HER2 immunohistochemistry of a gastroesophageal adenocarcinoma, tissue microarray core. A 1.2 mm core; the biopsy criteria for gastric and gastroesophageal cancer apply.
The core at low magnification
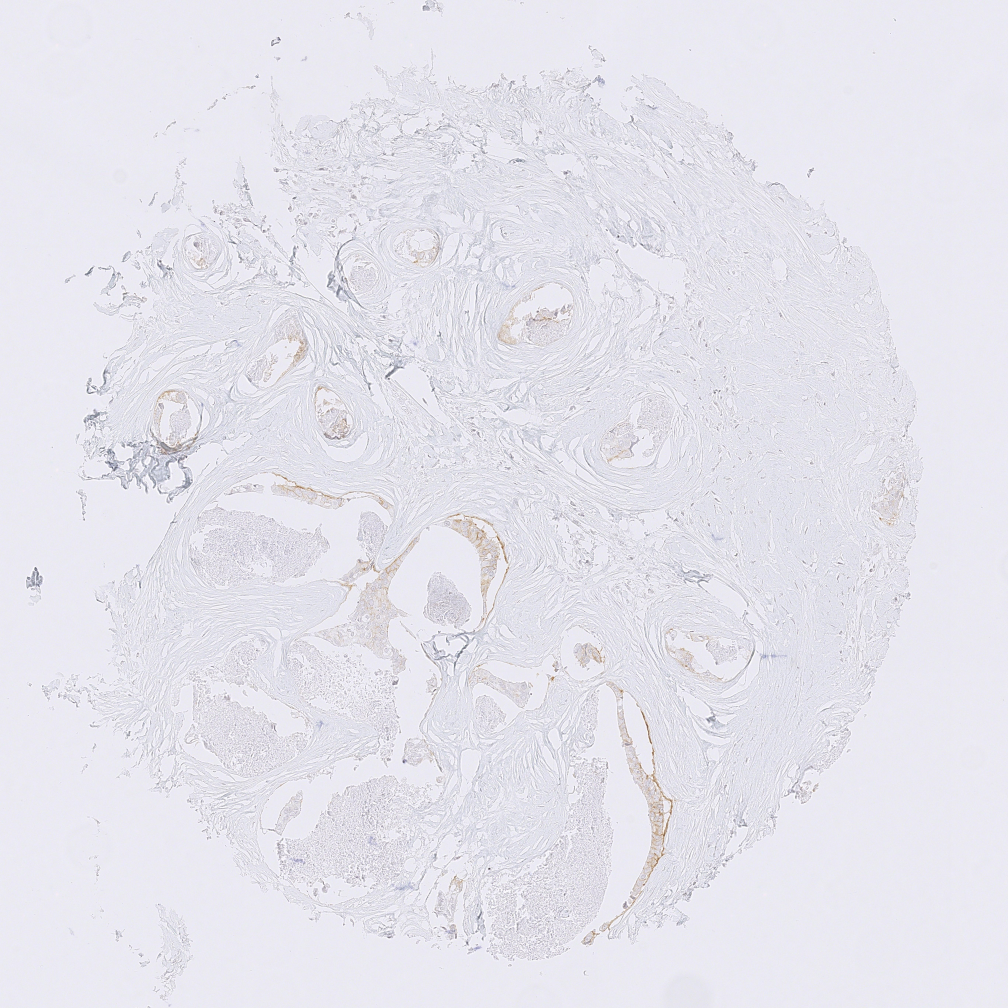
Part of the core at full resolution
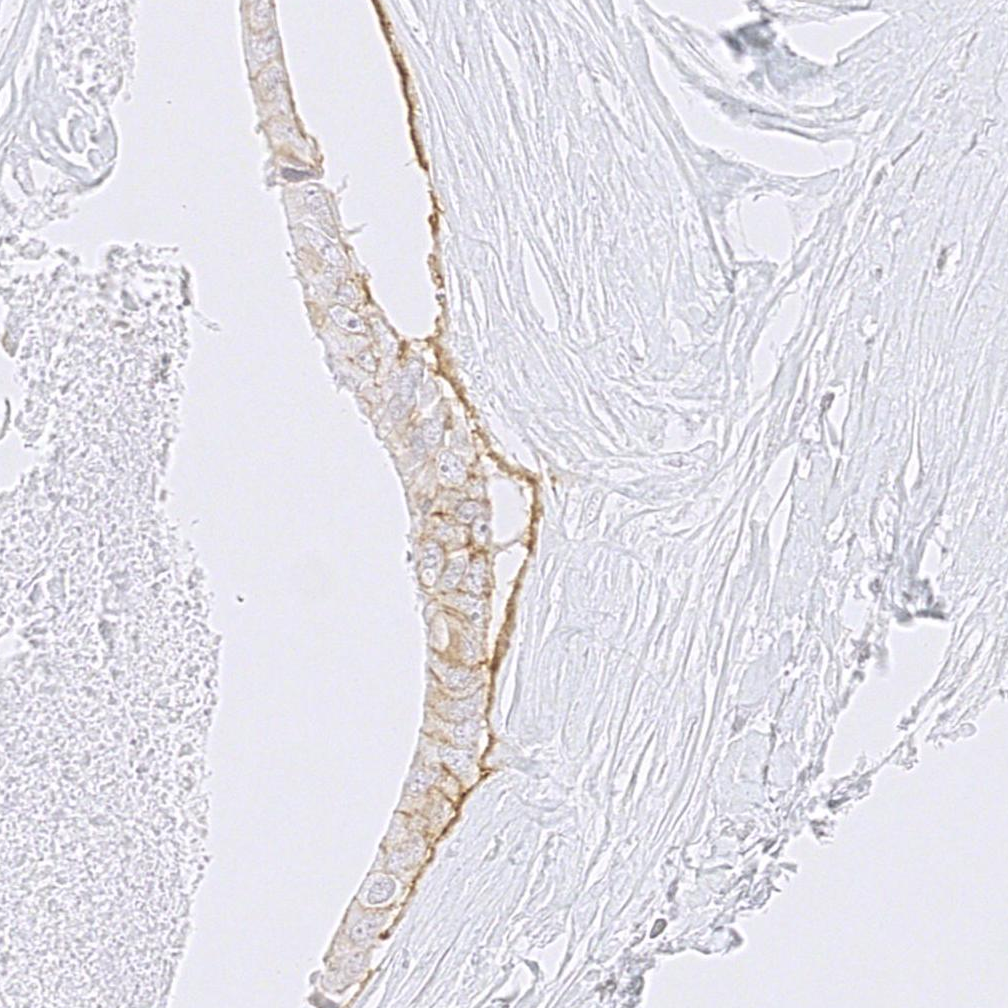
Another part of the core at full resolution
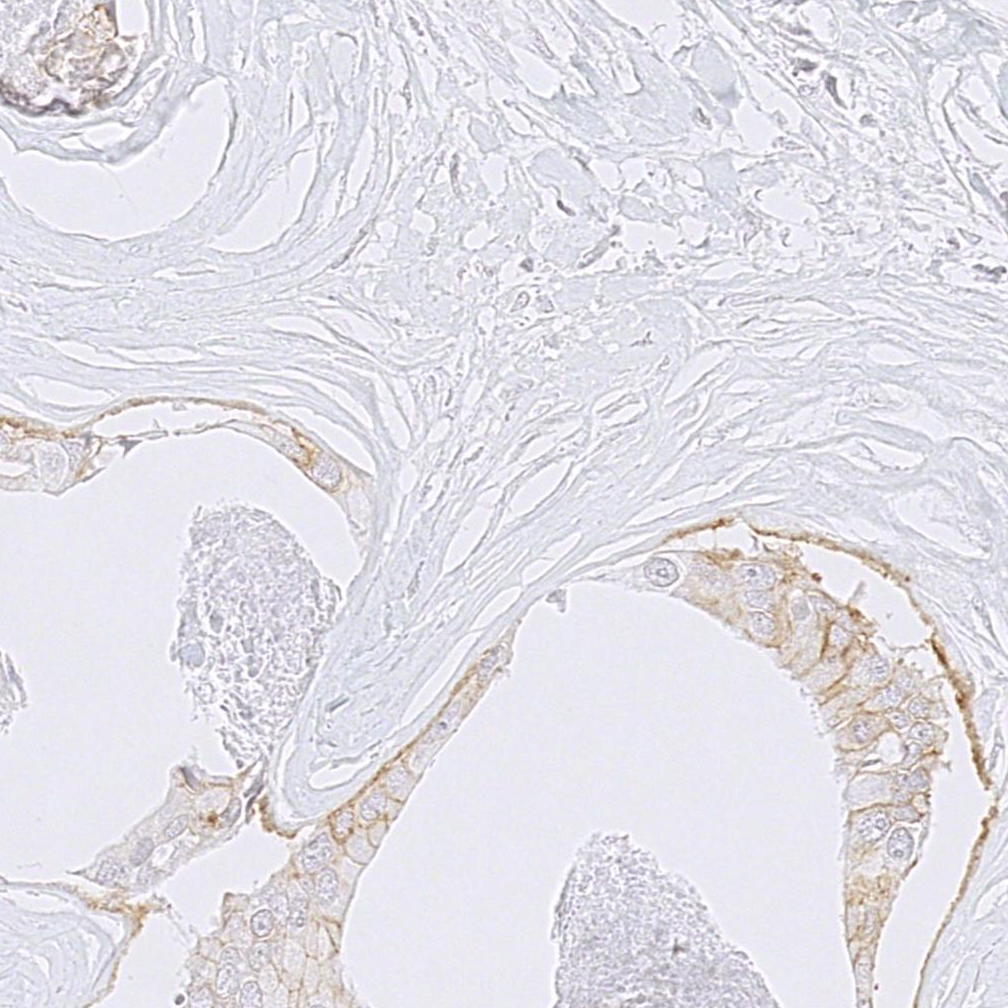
Negative for HER2 by immunohistochemistry (score 1+).